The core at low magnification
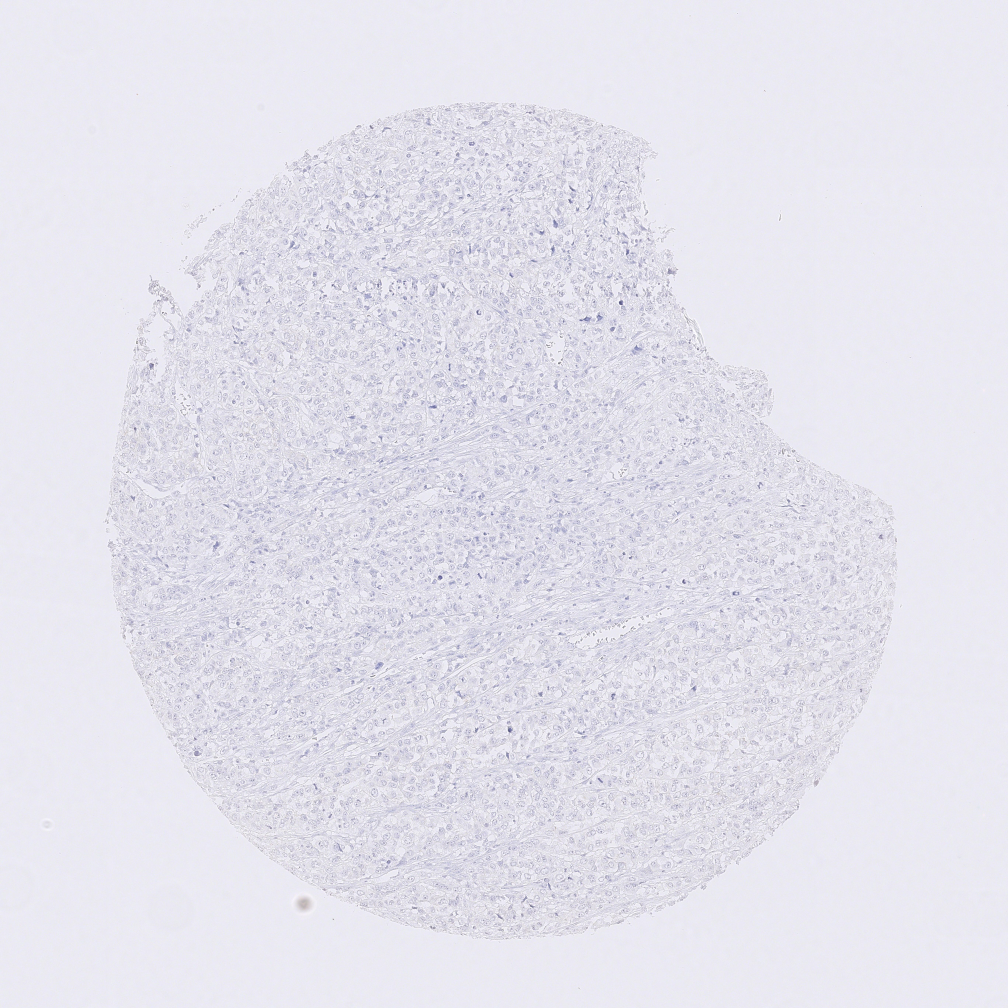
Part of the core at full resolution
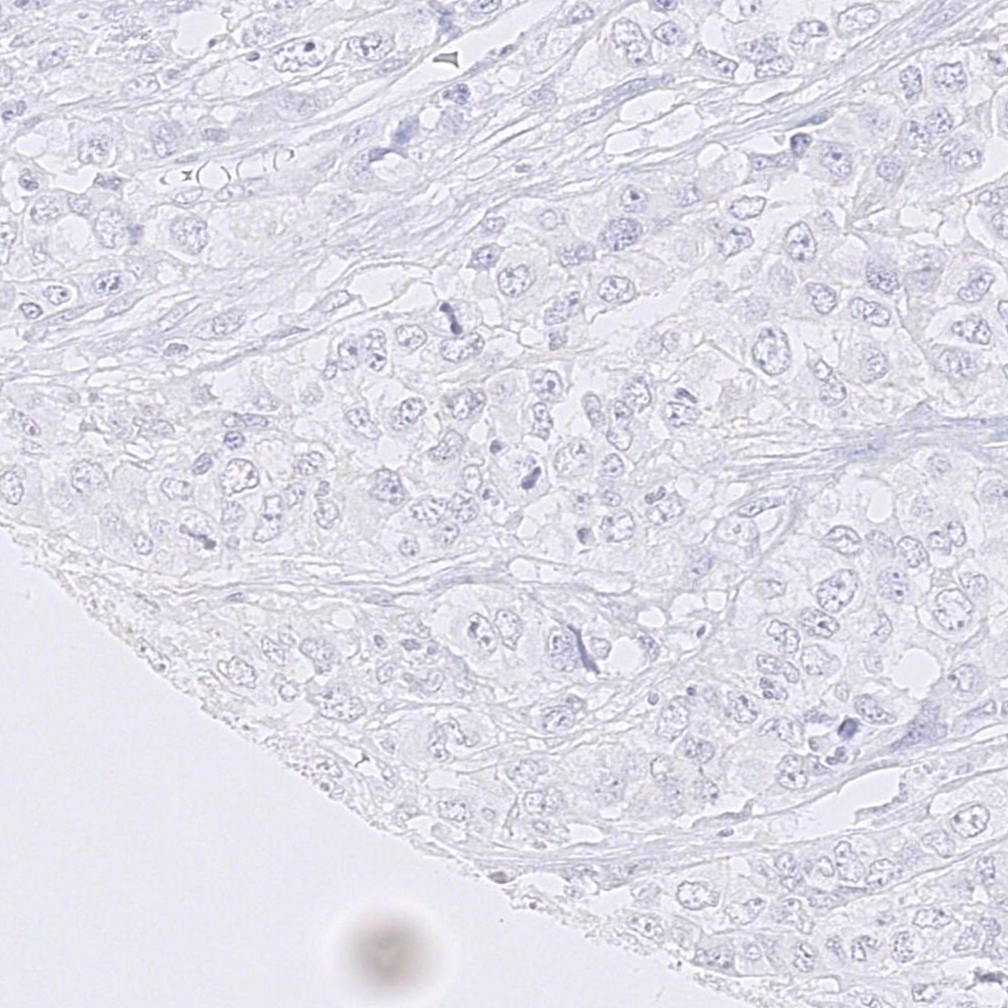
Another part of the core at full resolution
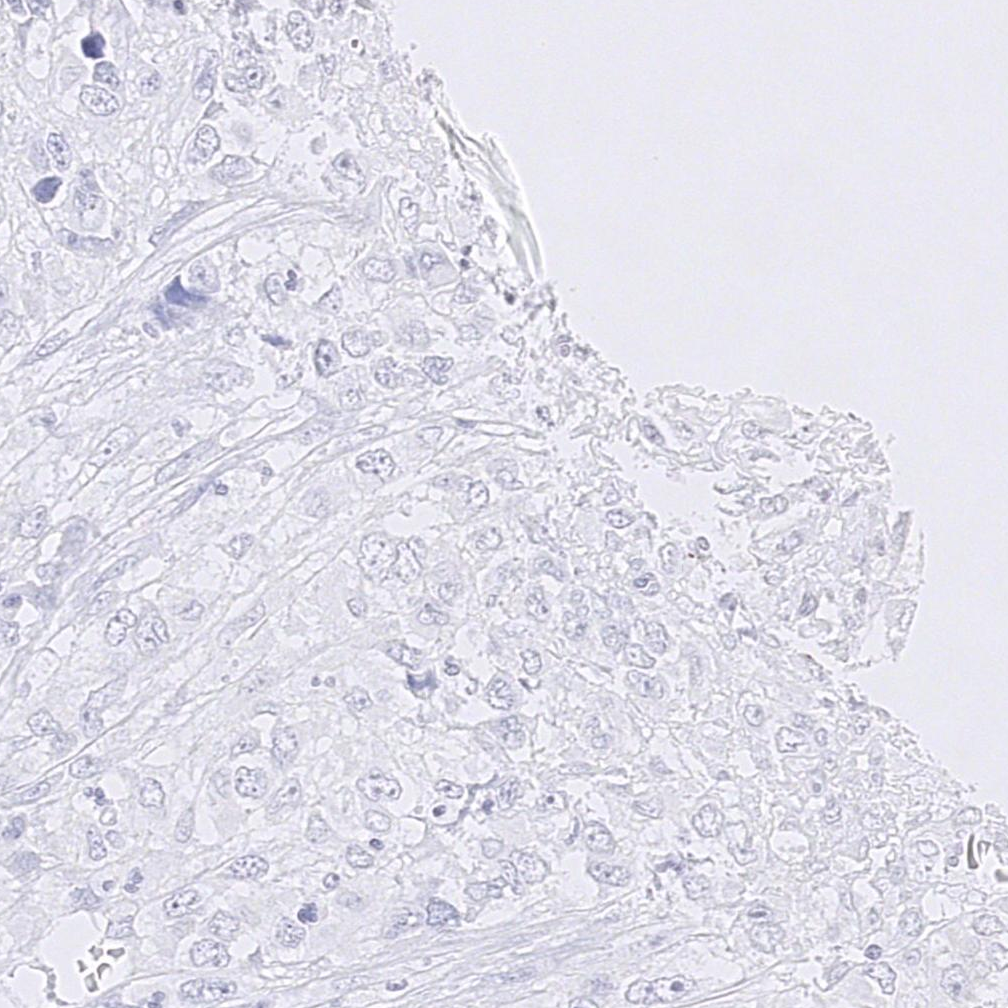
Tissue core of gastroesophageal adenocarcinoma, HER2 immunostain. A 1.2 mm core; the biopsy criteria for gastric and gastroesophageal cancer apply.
Score 0, which is negative.